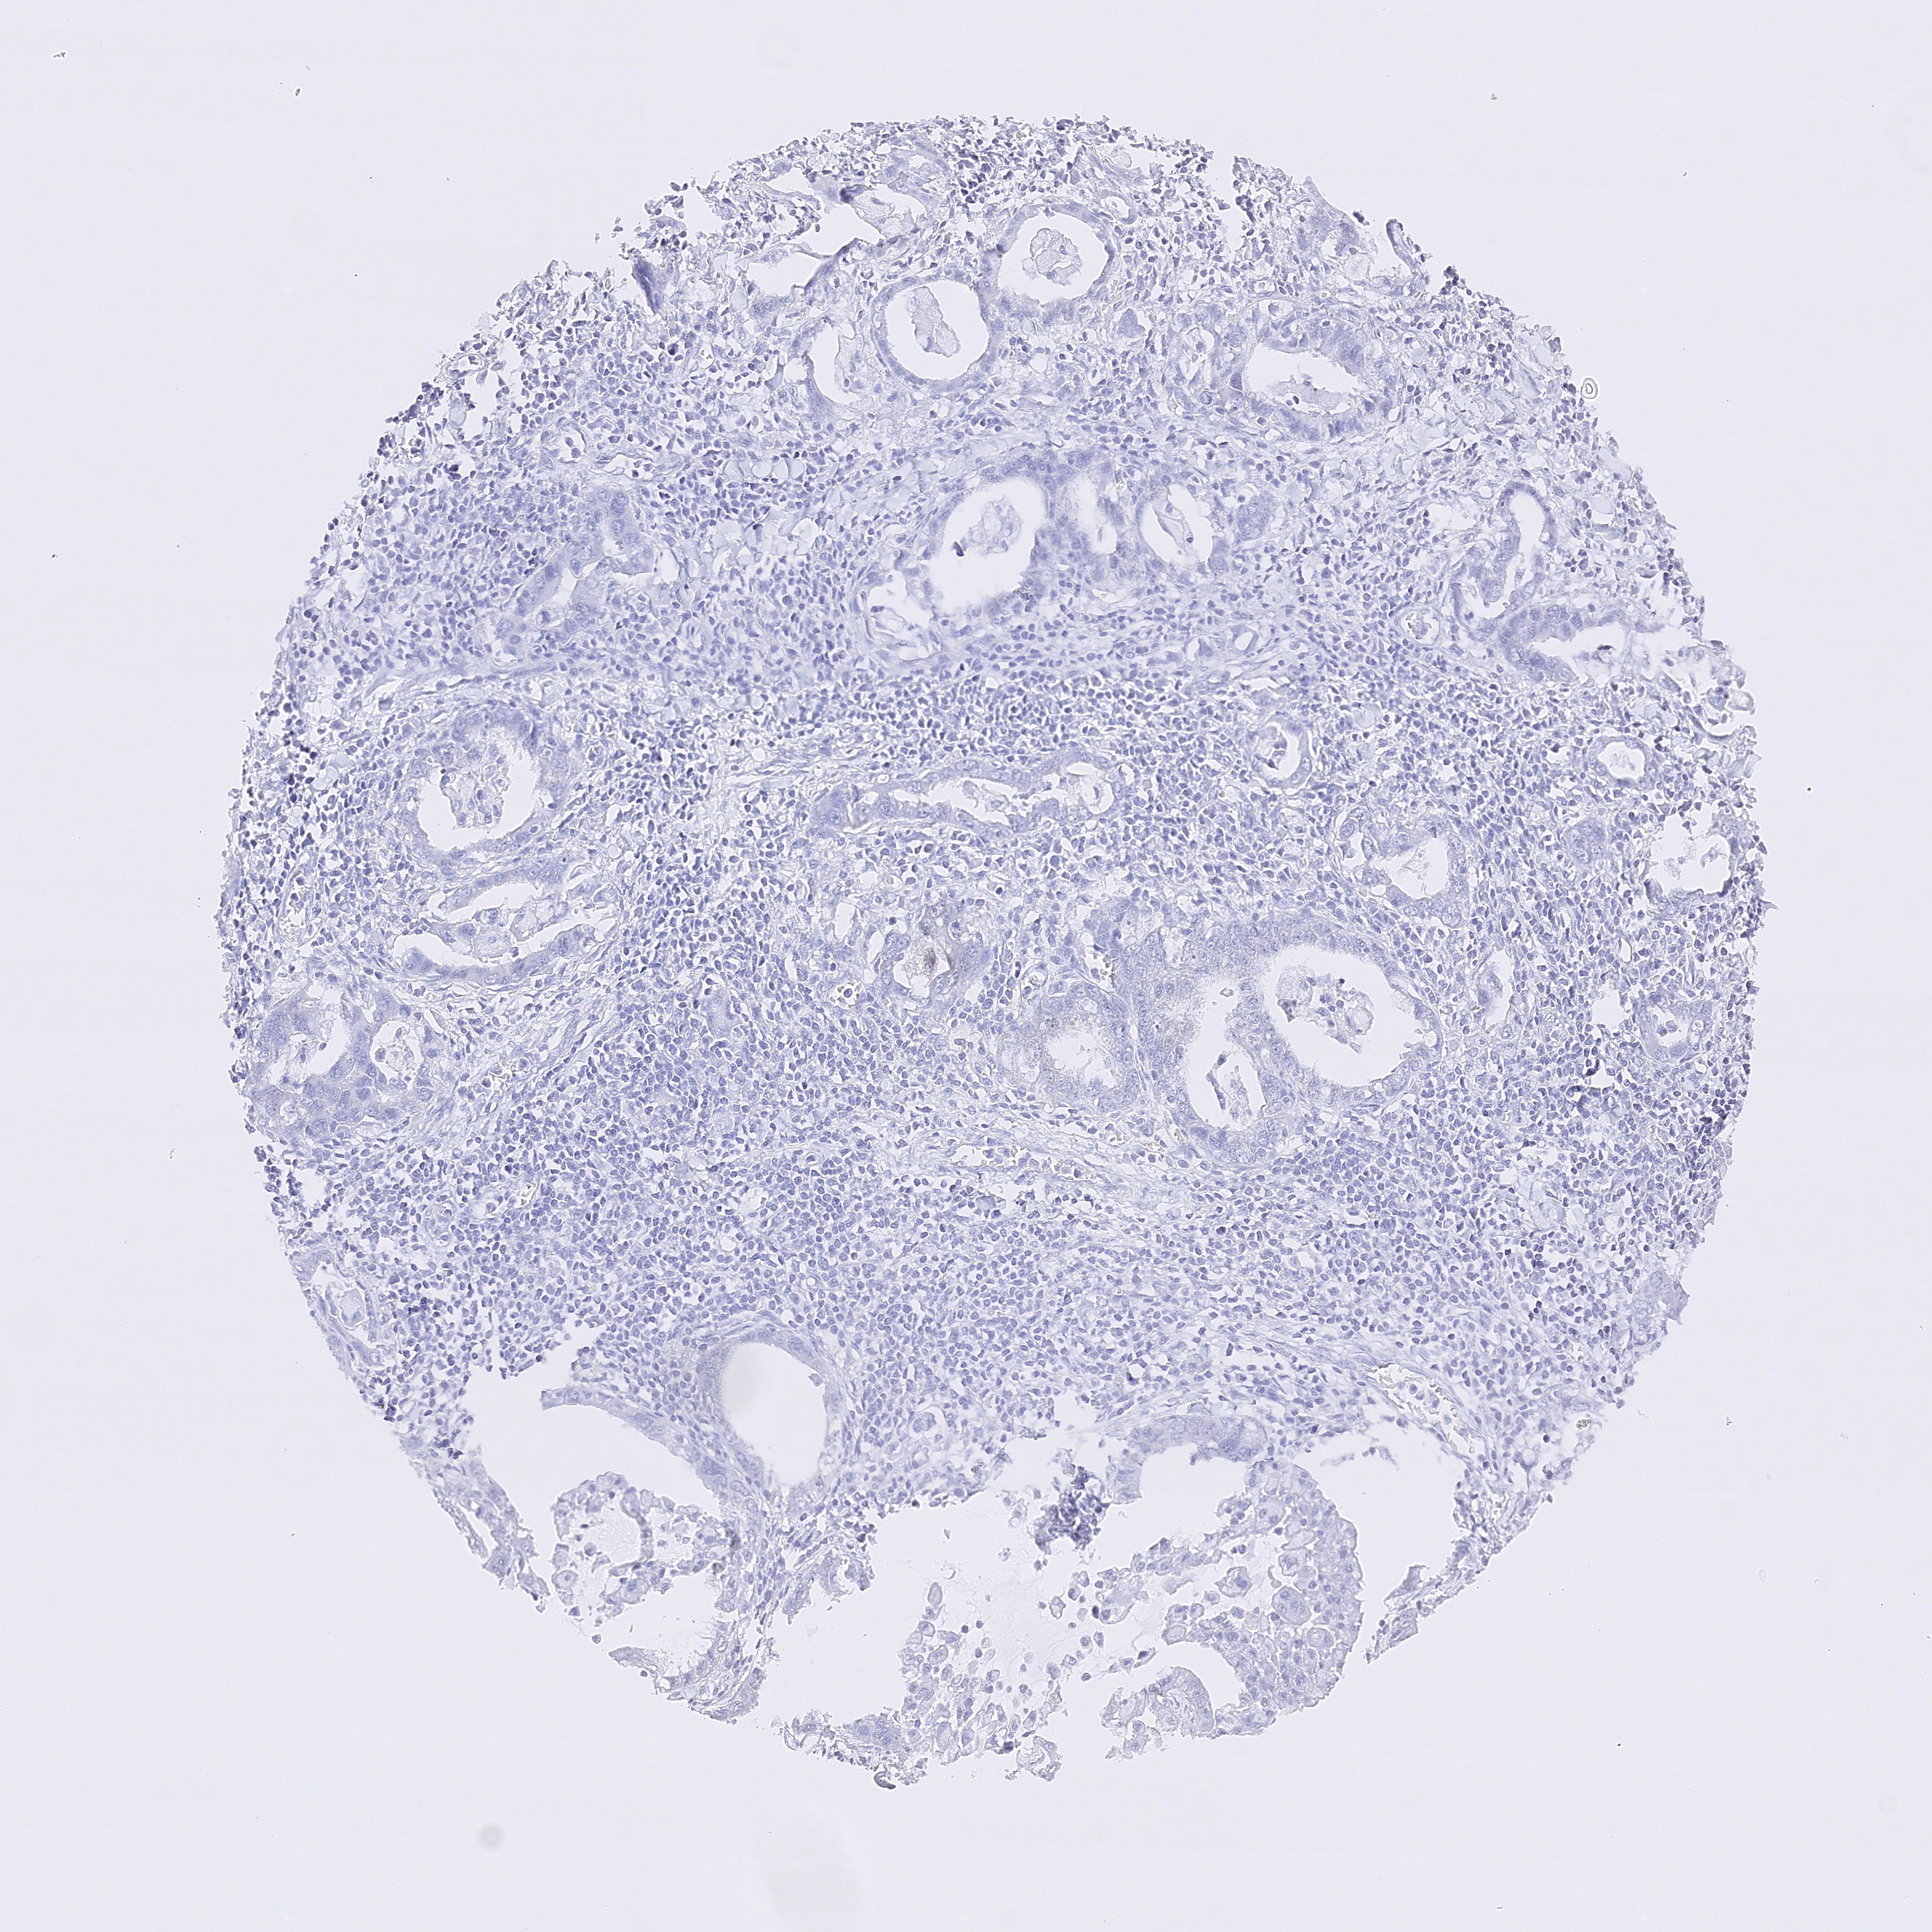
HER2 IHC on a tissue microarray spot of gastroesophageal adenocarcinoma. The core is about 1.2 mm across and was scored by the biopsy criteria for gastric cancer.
{"her2_score": "0", "interpretation": "negative"}